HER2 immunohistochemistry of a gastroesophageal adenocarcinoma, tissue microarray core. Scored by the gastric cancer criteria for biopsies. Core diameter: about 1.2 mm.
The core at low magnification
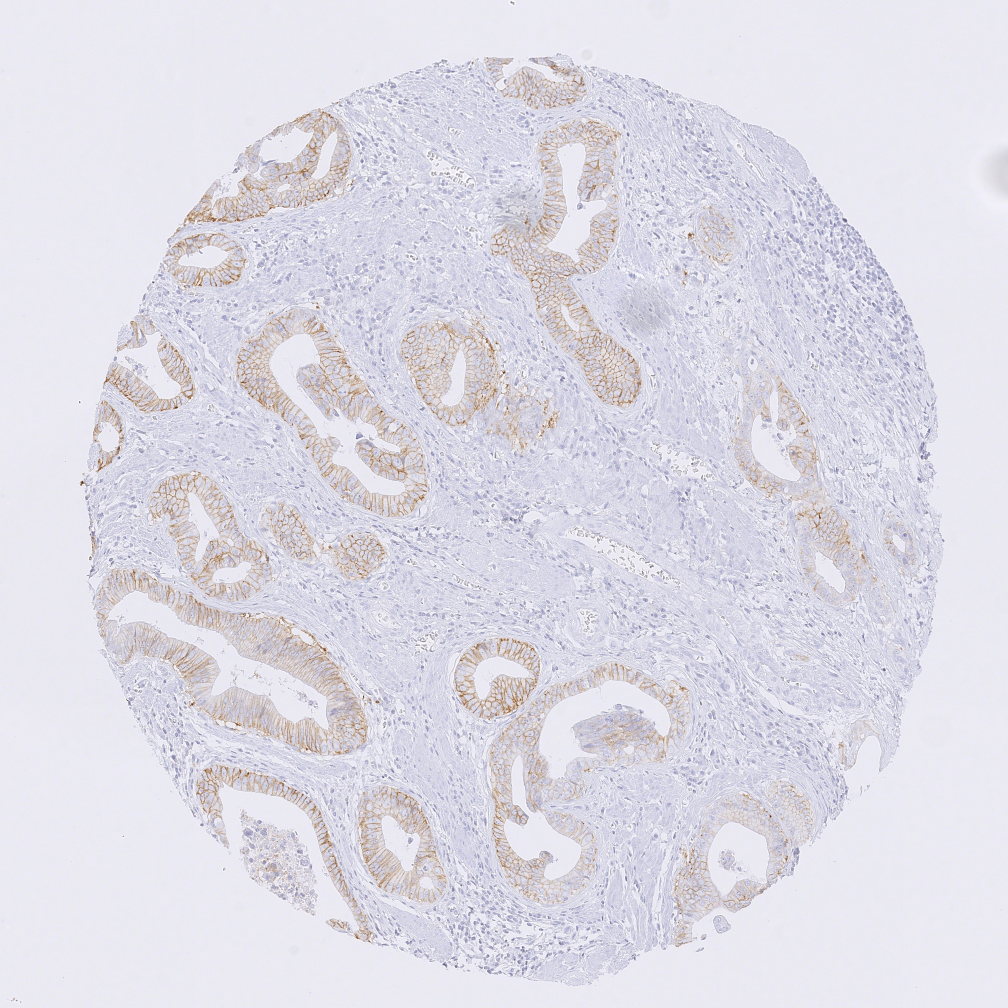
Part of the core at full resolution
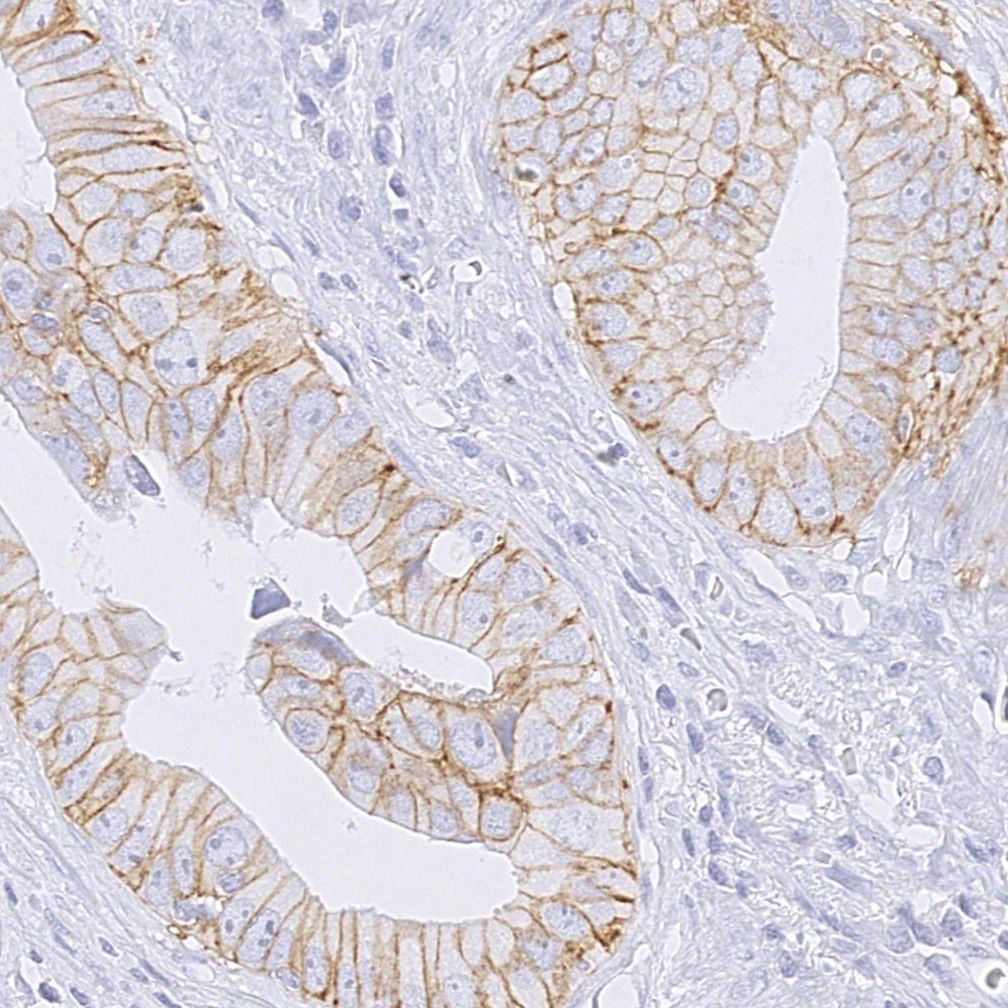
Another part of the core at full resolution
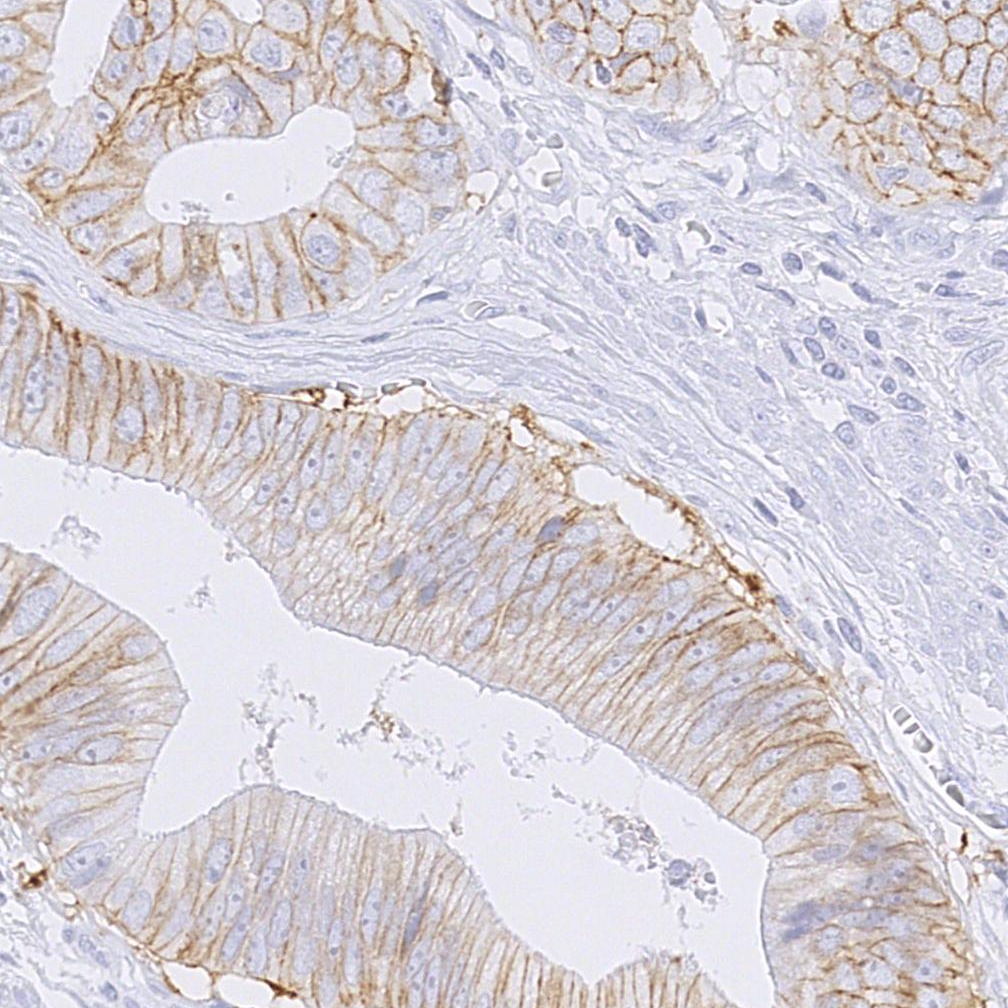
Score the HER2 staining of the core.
HER2 score: 2+, equivocal. This score means weak to moderate complete, basolateral or lateral membrane staining in a group of at least 5 tumor cells.
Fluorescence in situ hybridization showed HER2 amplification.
IHC 2+ with this result gives a final HER2 status of positive.